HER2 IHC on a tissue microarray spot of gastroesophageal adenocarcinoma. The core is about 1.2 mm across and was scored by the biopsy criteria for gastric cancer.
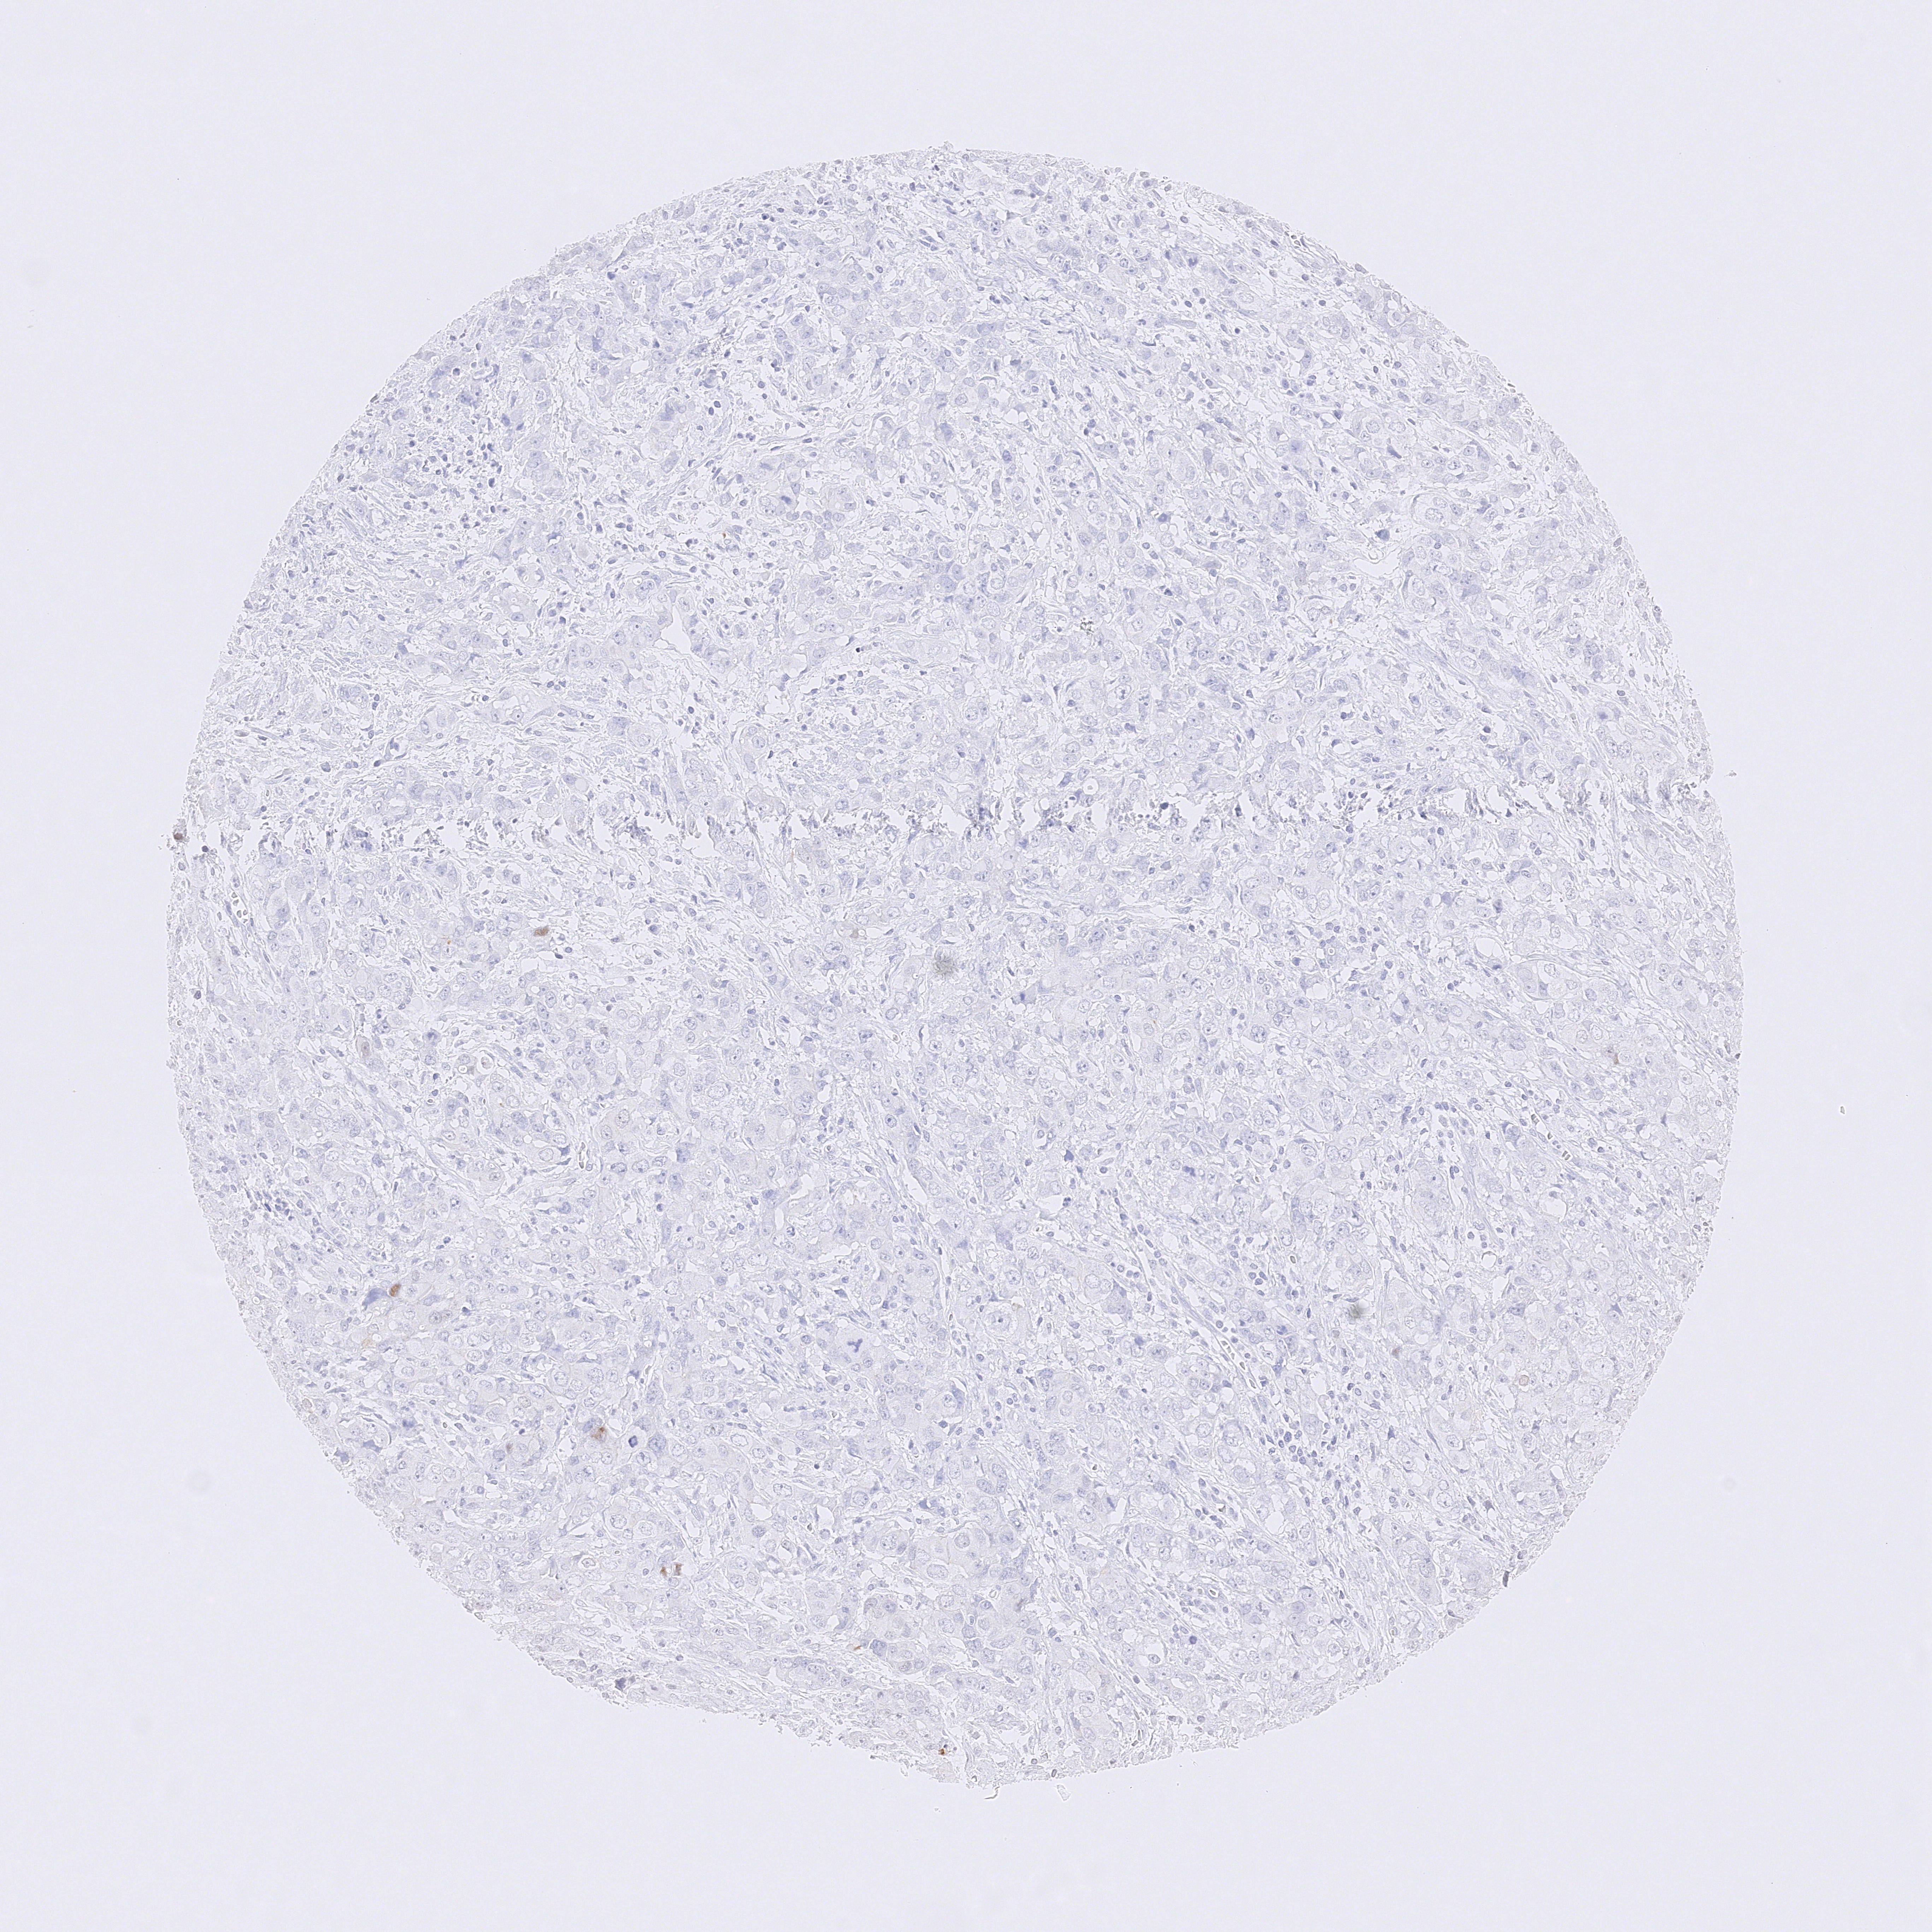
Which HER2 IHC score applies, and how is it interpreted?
HER2 IHC score 0, defined as no membrane staining, or staining in fewer than 5 tumor cells. The result is negative.